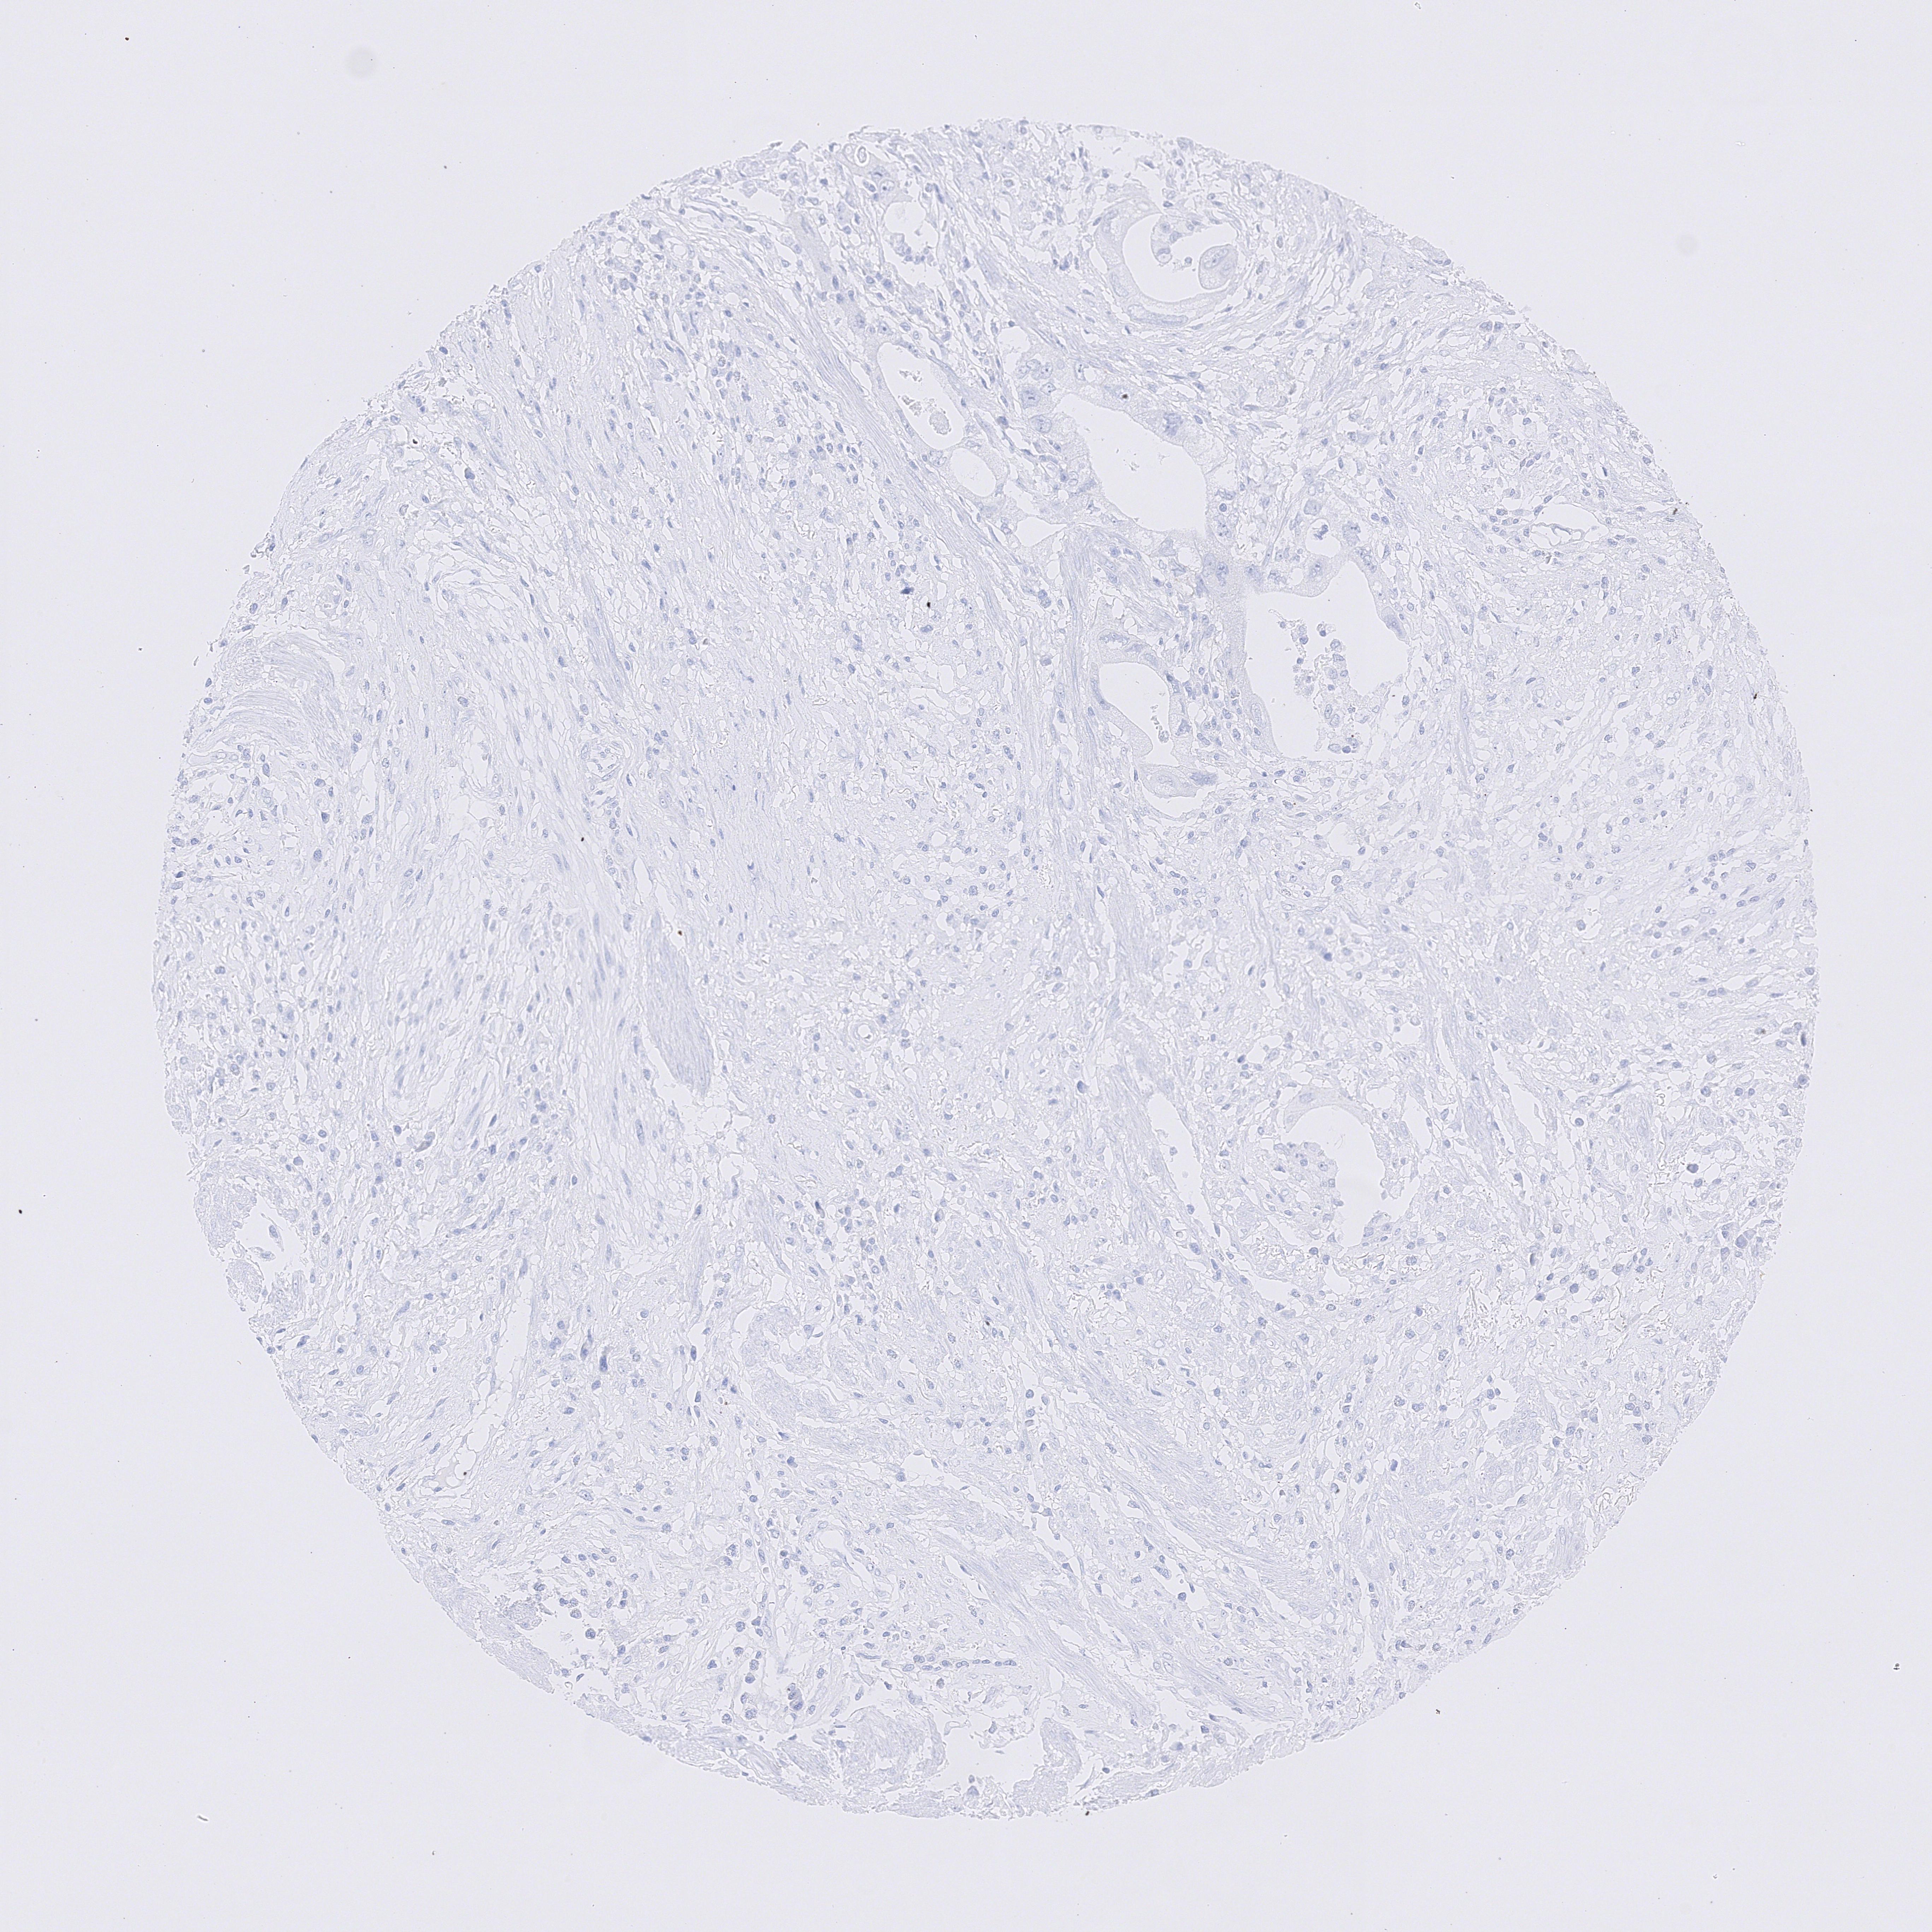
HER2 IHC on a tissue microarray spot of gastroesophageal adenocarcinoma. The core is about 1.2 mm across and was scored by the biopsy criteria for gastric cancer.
HER2 score 0, defined as no membrane staining, or staining in fewer than 5 tumor cells. The result is negative.